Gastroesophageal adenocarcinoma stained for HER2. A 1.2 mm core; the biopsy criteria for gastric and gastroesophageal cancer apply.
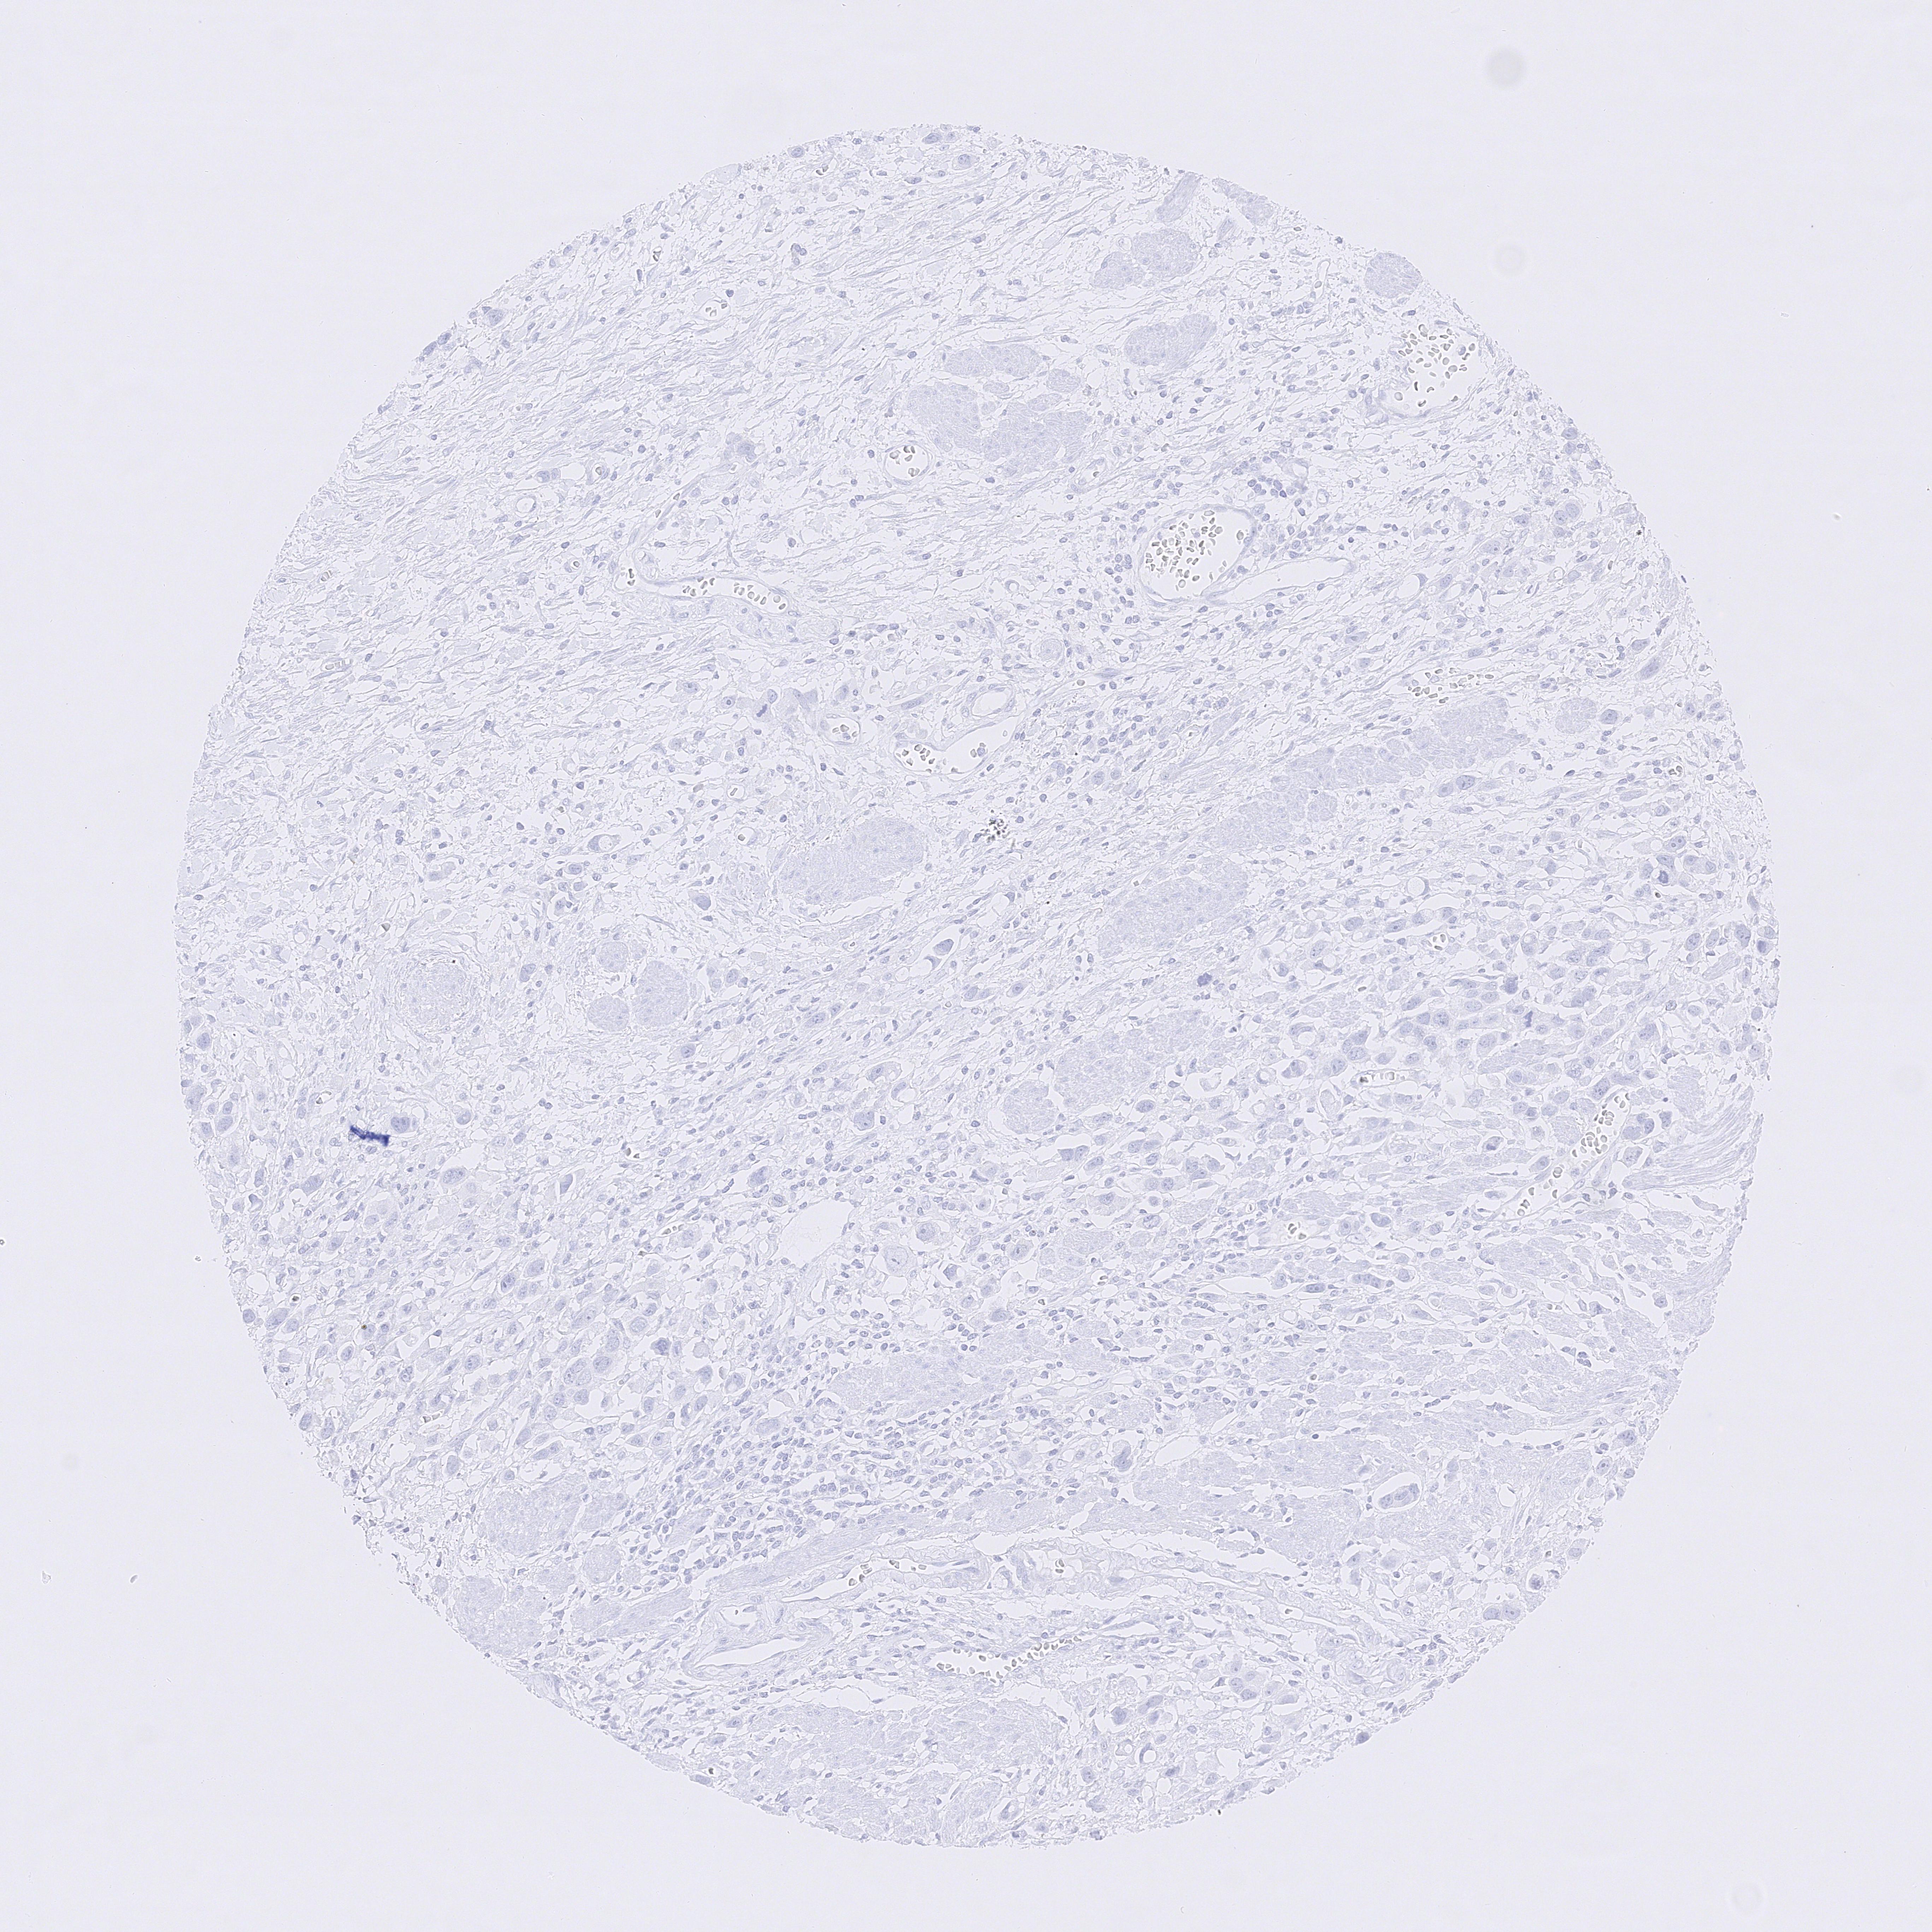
HER2 IHC score: 0
Interpretation: negative